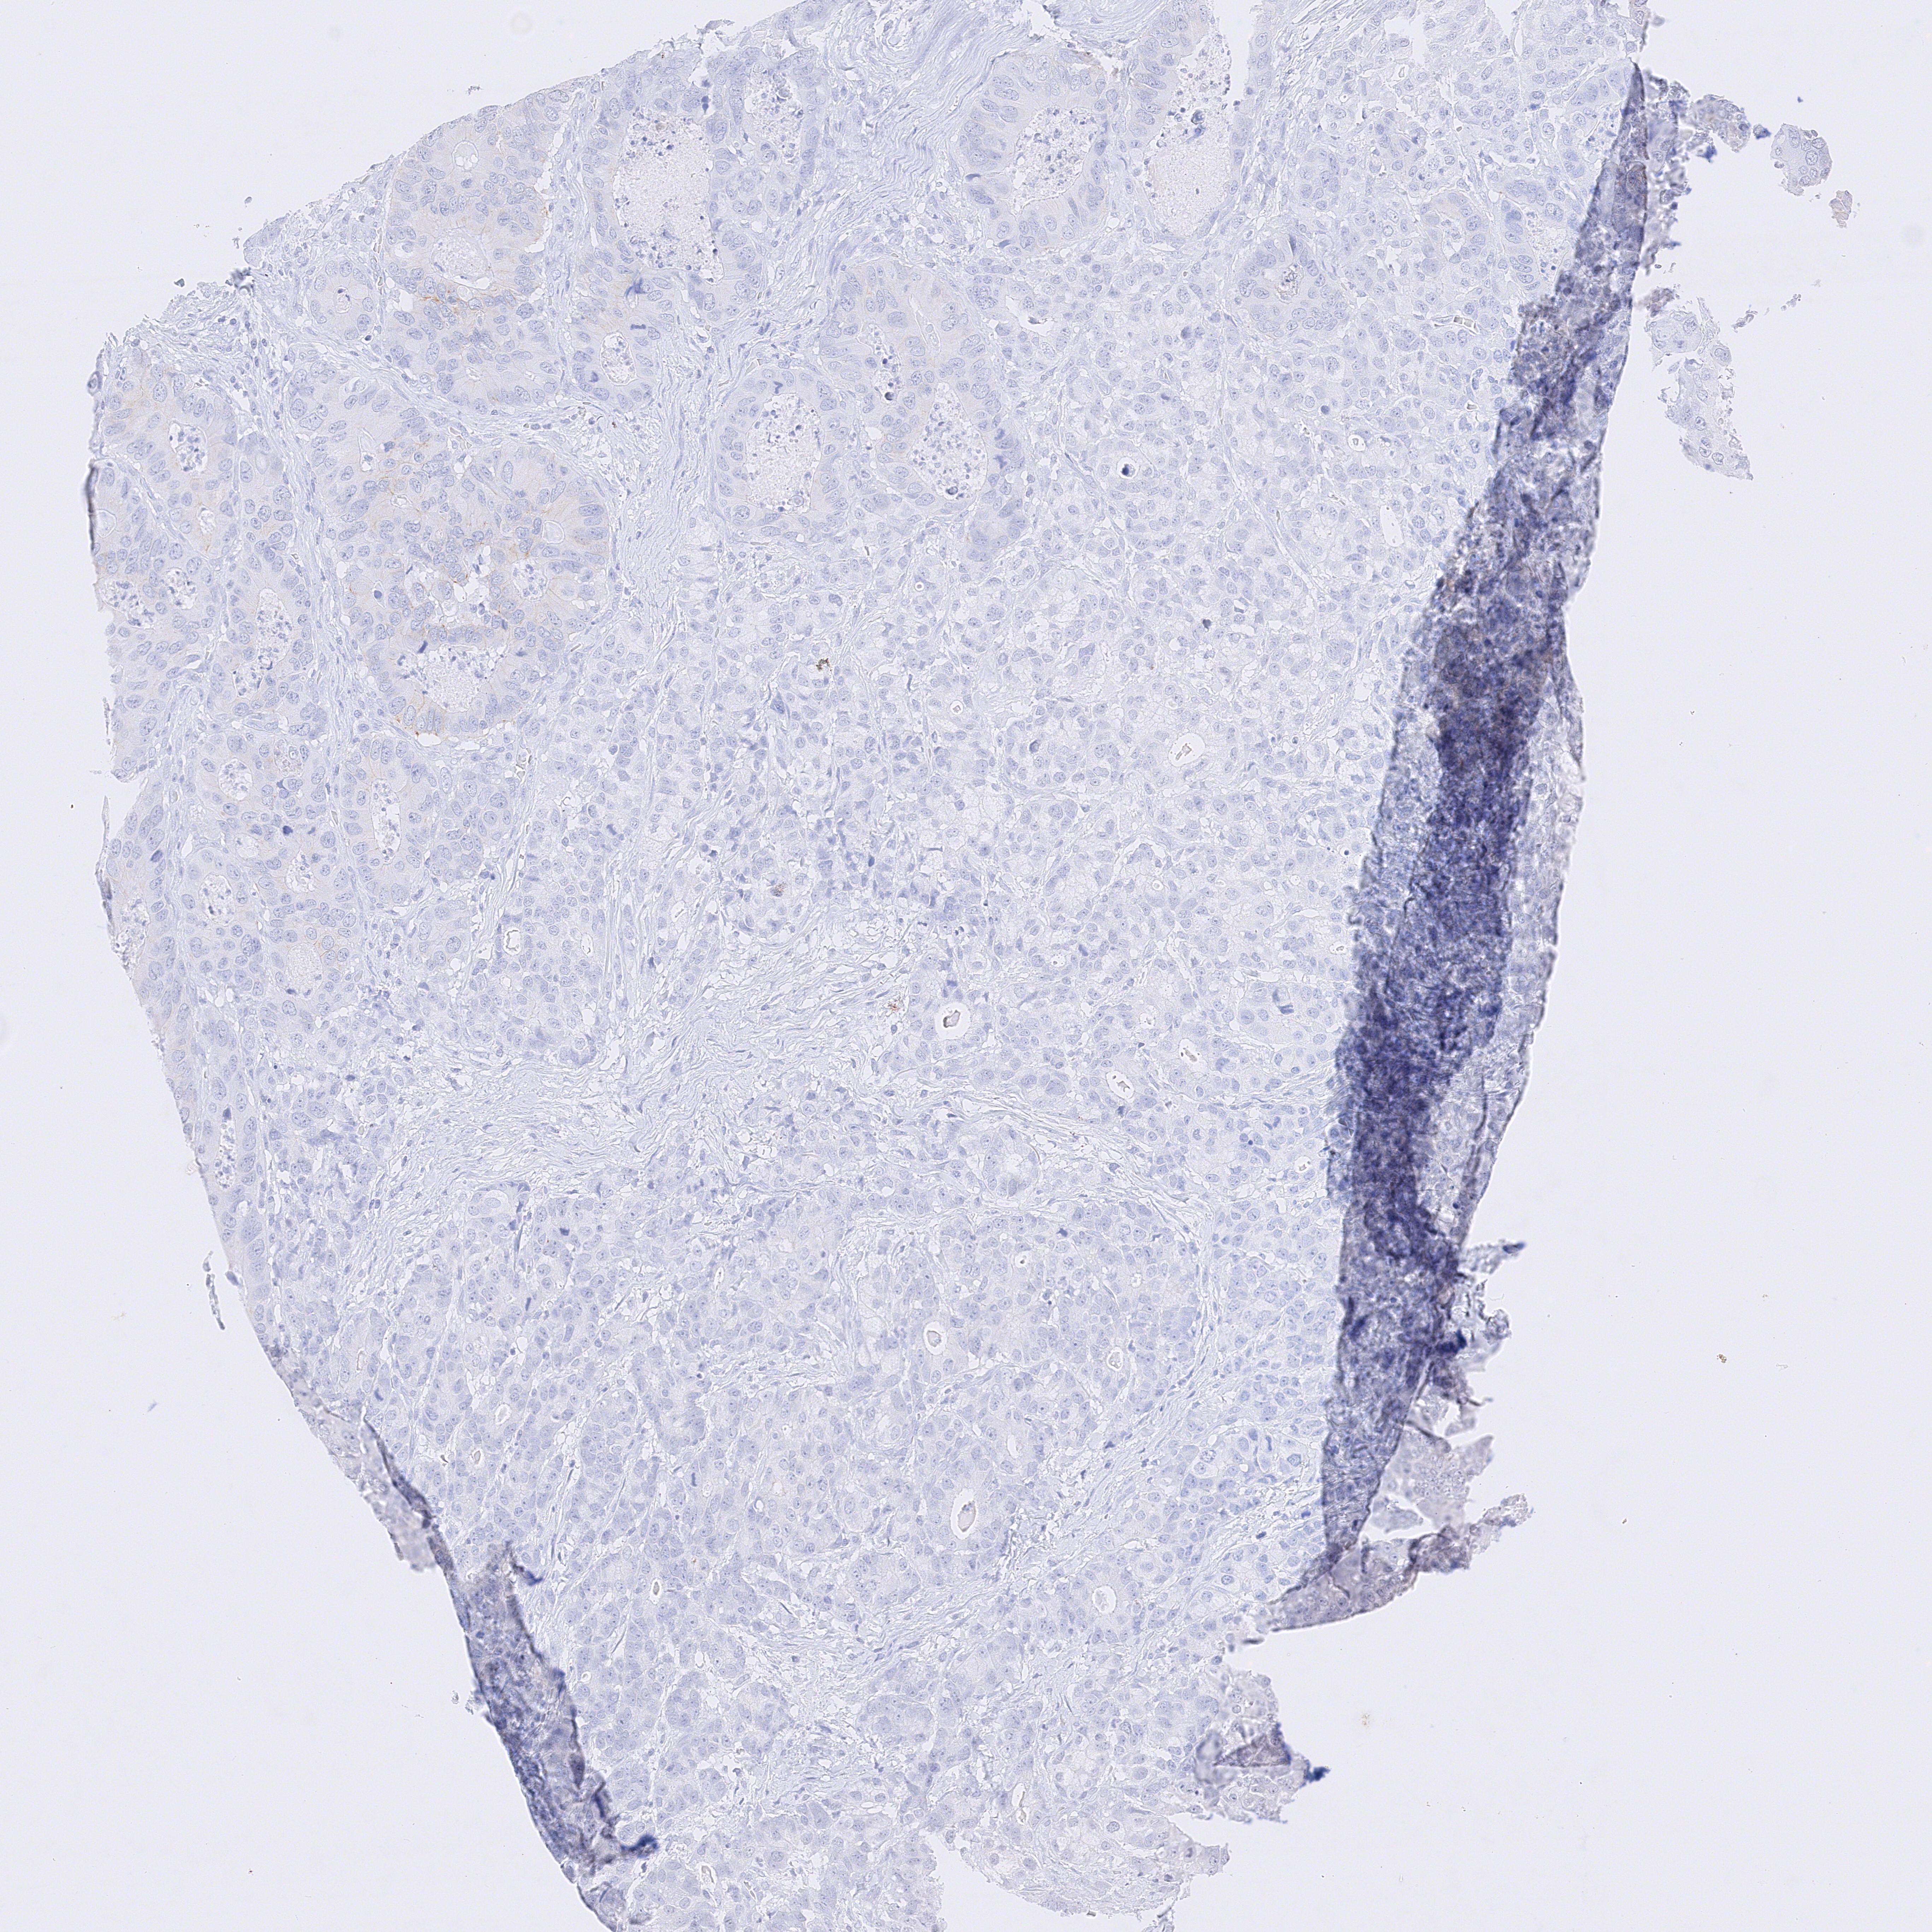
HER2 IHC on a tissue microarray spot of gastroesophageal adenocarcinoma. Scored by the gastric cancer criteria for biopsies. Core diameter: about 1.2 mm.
HER2 score: 0
Interpretation: negative